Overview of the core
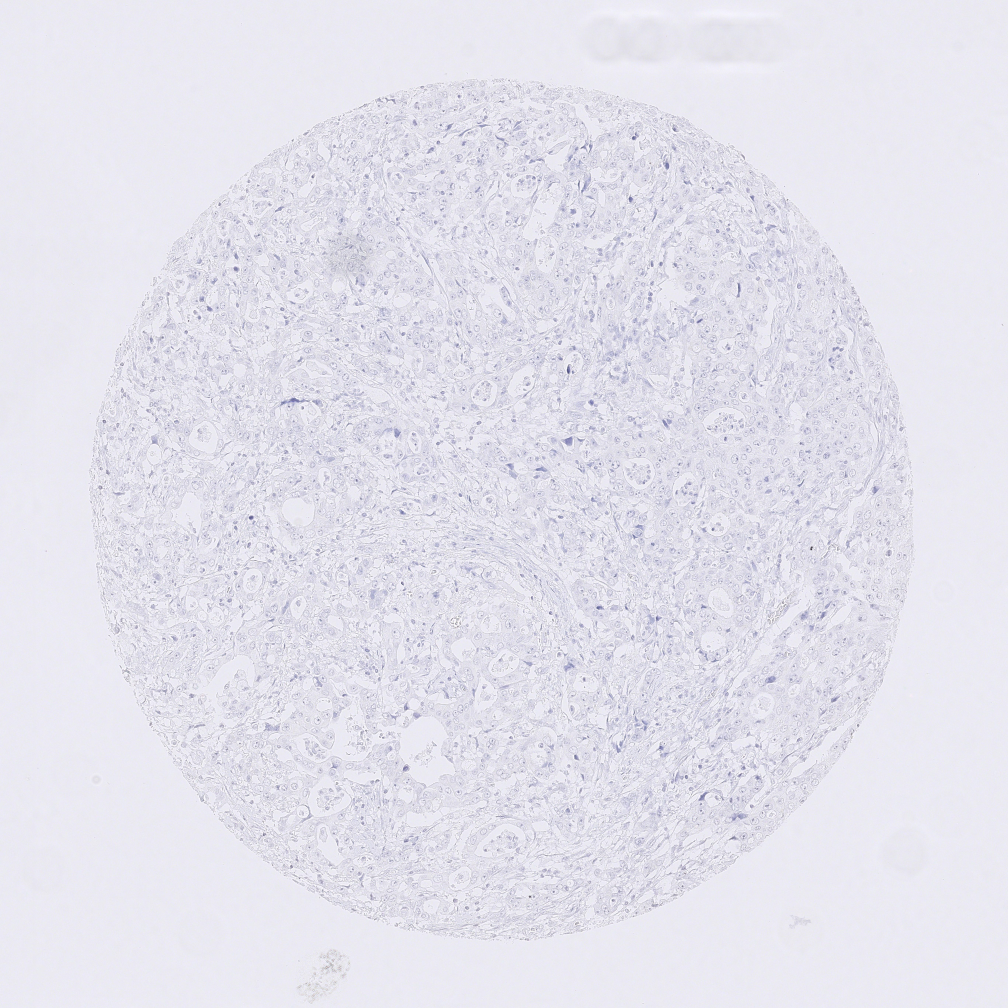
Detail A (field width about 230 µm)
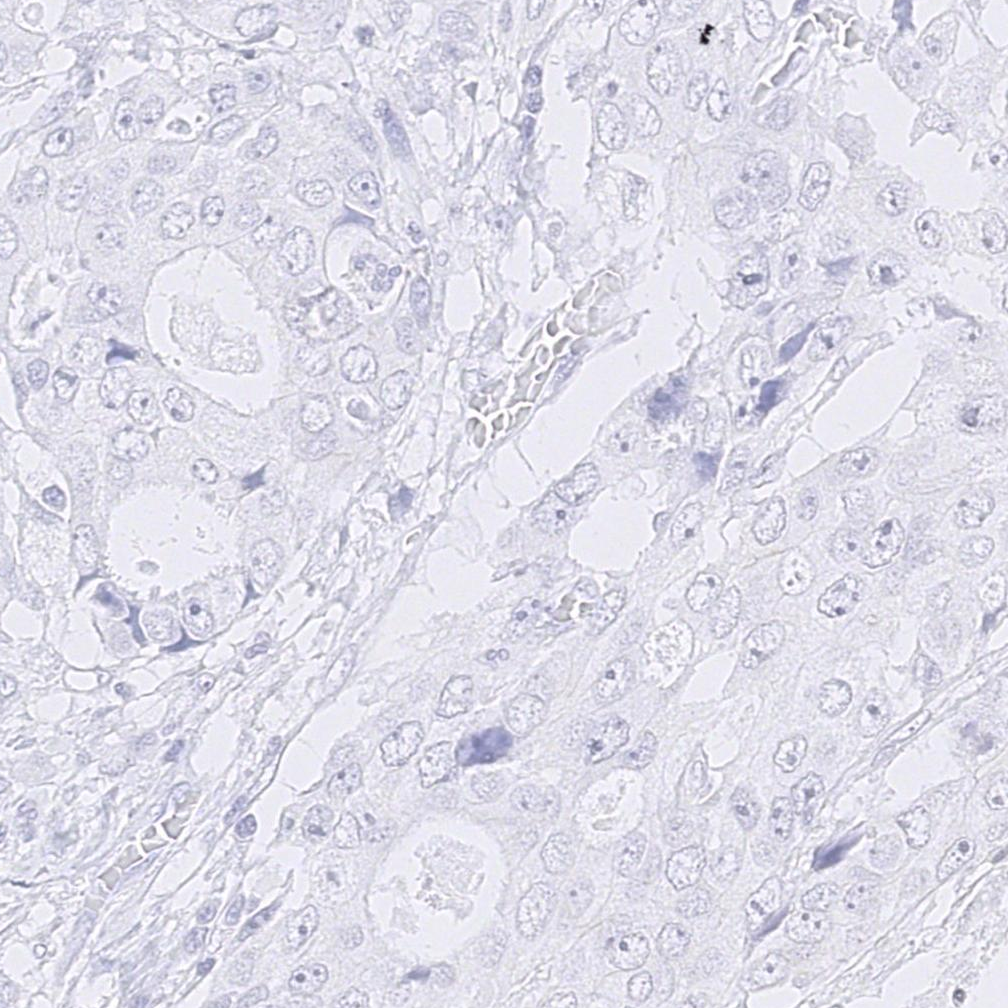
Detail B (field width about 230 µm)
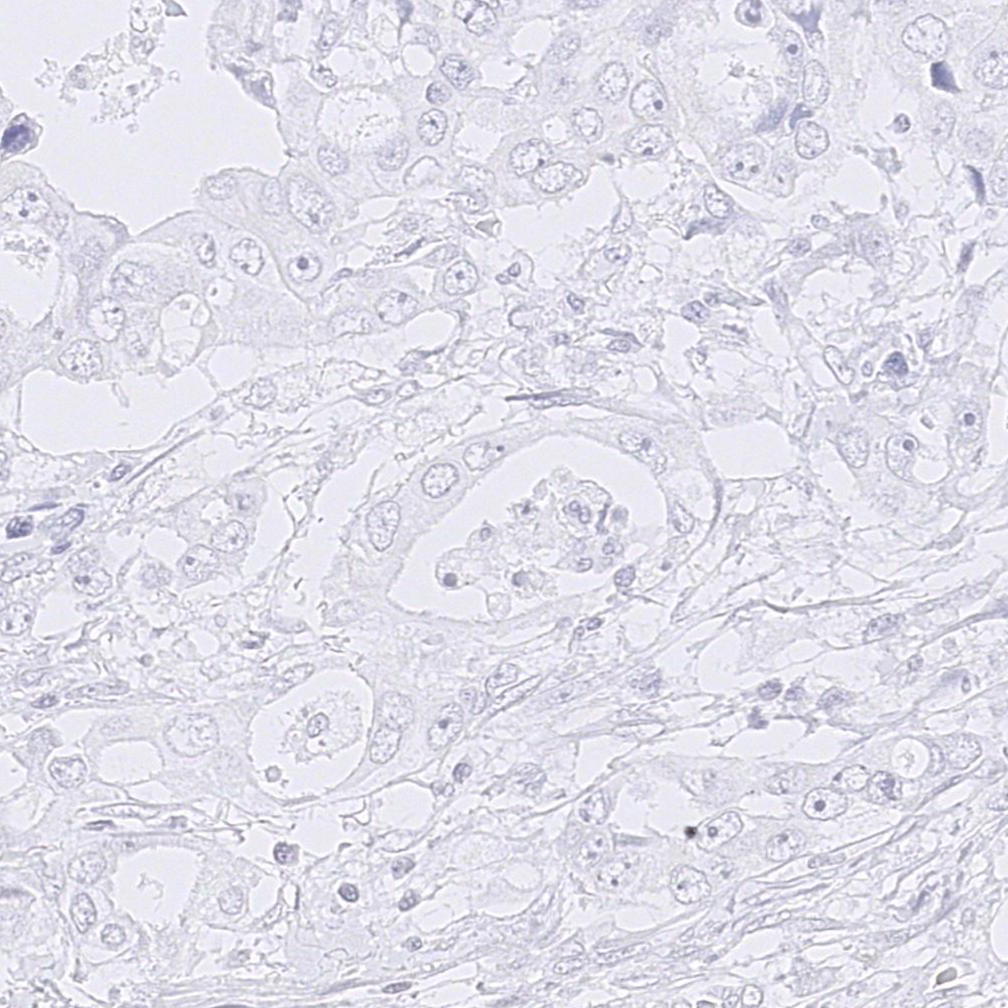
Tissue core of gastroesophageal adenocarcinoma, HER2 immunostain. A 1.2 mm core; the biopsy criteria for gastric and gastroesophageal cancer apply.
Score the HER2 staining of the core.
HER2 score 0, negative.